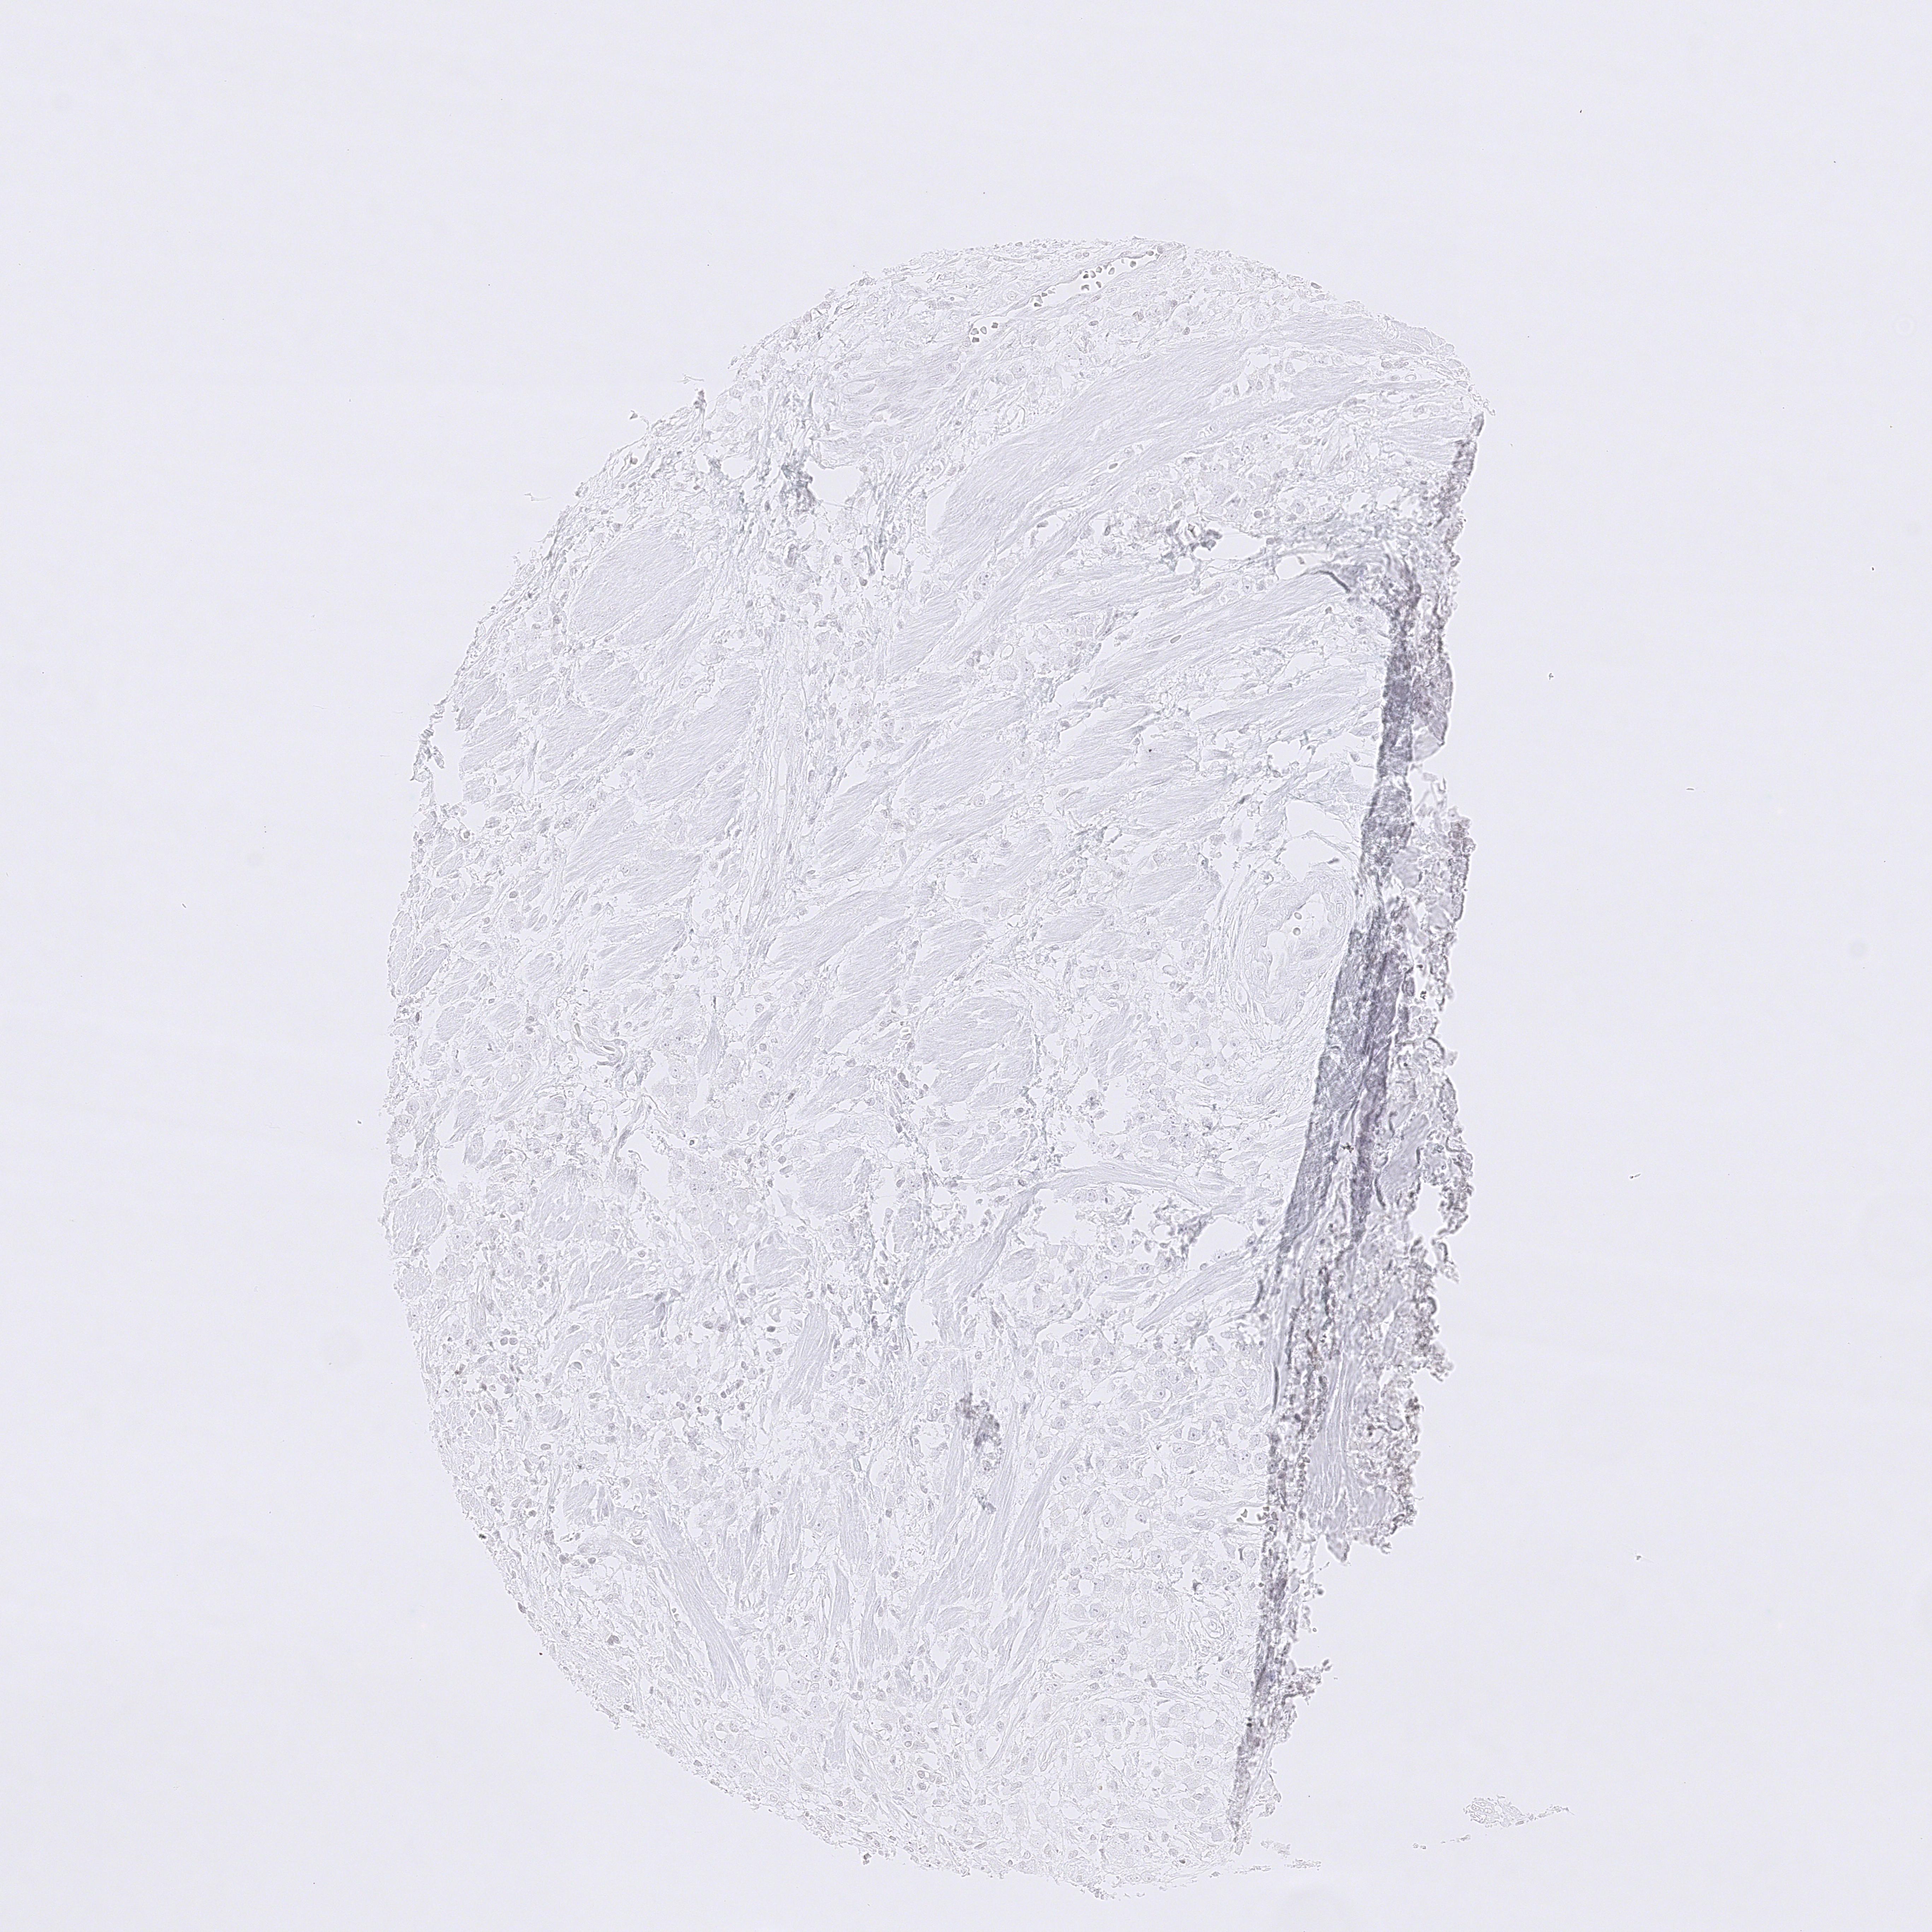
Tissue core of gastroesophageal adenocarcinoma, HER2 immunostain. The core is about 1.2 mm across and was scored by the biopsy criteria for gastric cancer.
IHC score 0, defined as no membrane staining, or staining in fewer than 5 tumor cells. The result is negative.